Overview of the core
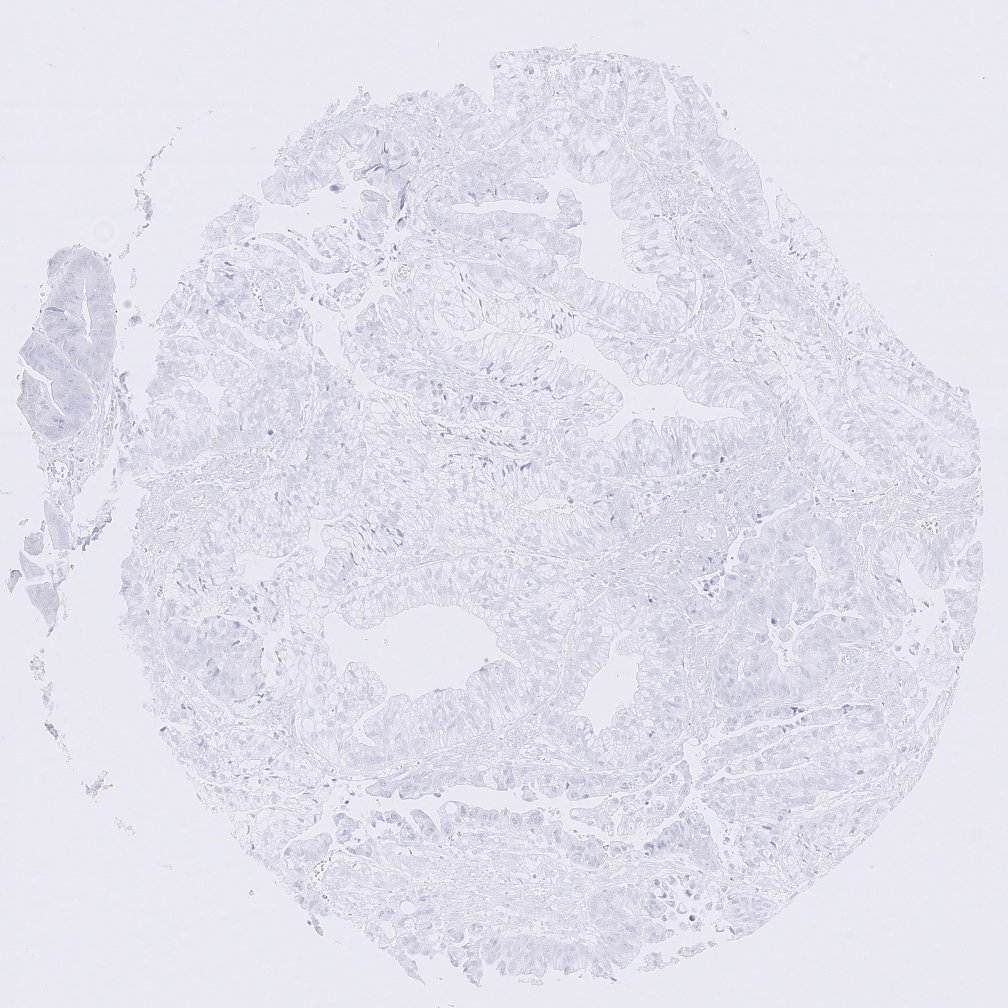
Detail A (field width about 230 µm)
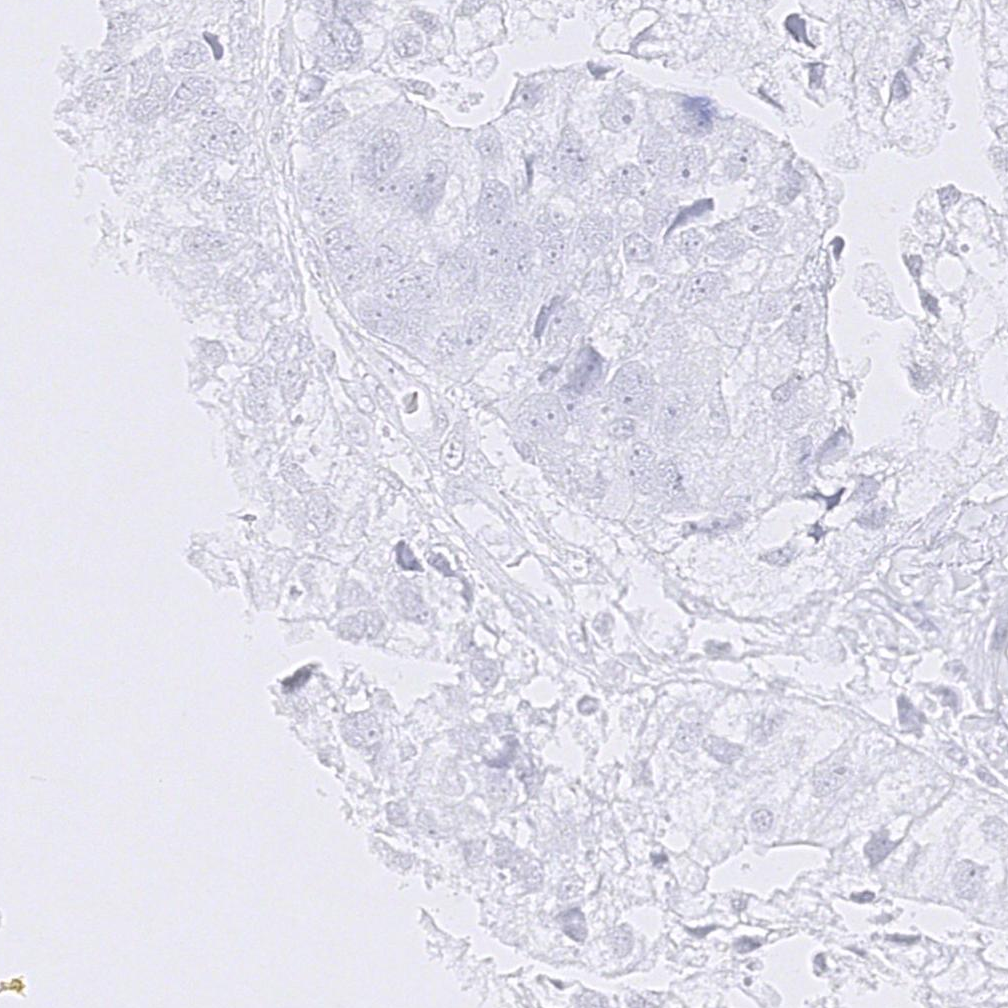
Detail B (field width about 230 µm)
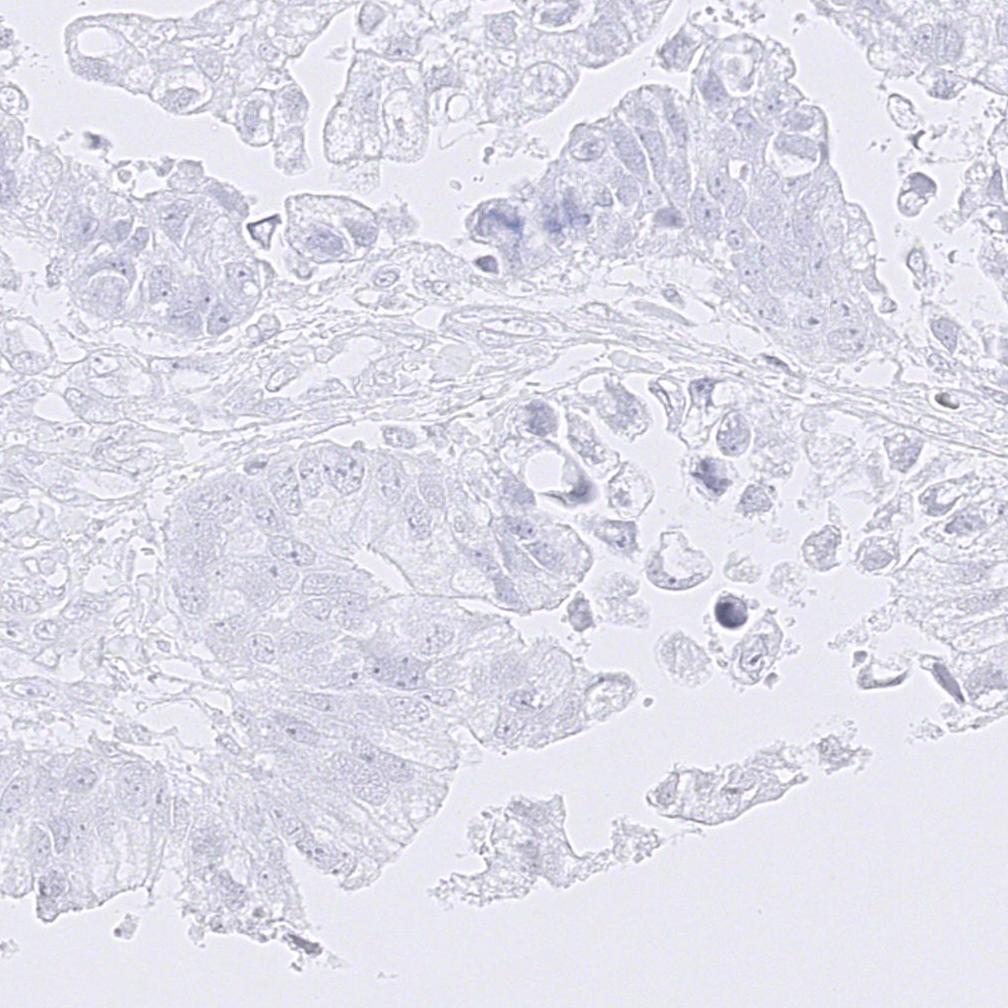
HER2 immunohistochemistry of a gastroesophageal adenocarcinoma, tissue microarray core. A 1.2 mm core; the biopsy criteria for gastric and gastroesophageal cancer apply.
HER2 score: 0
Interpretation: negative